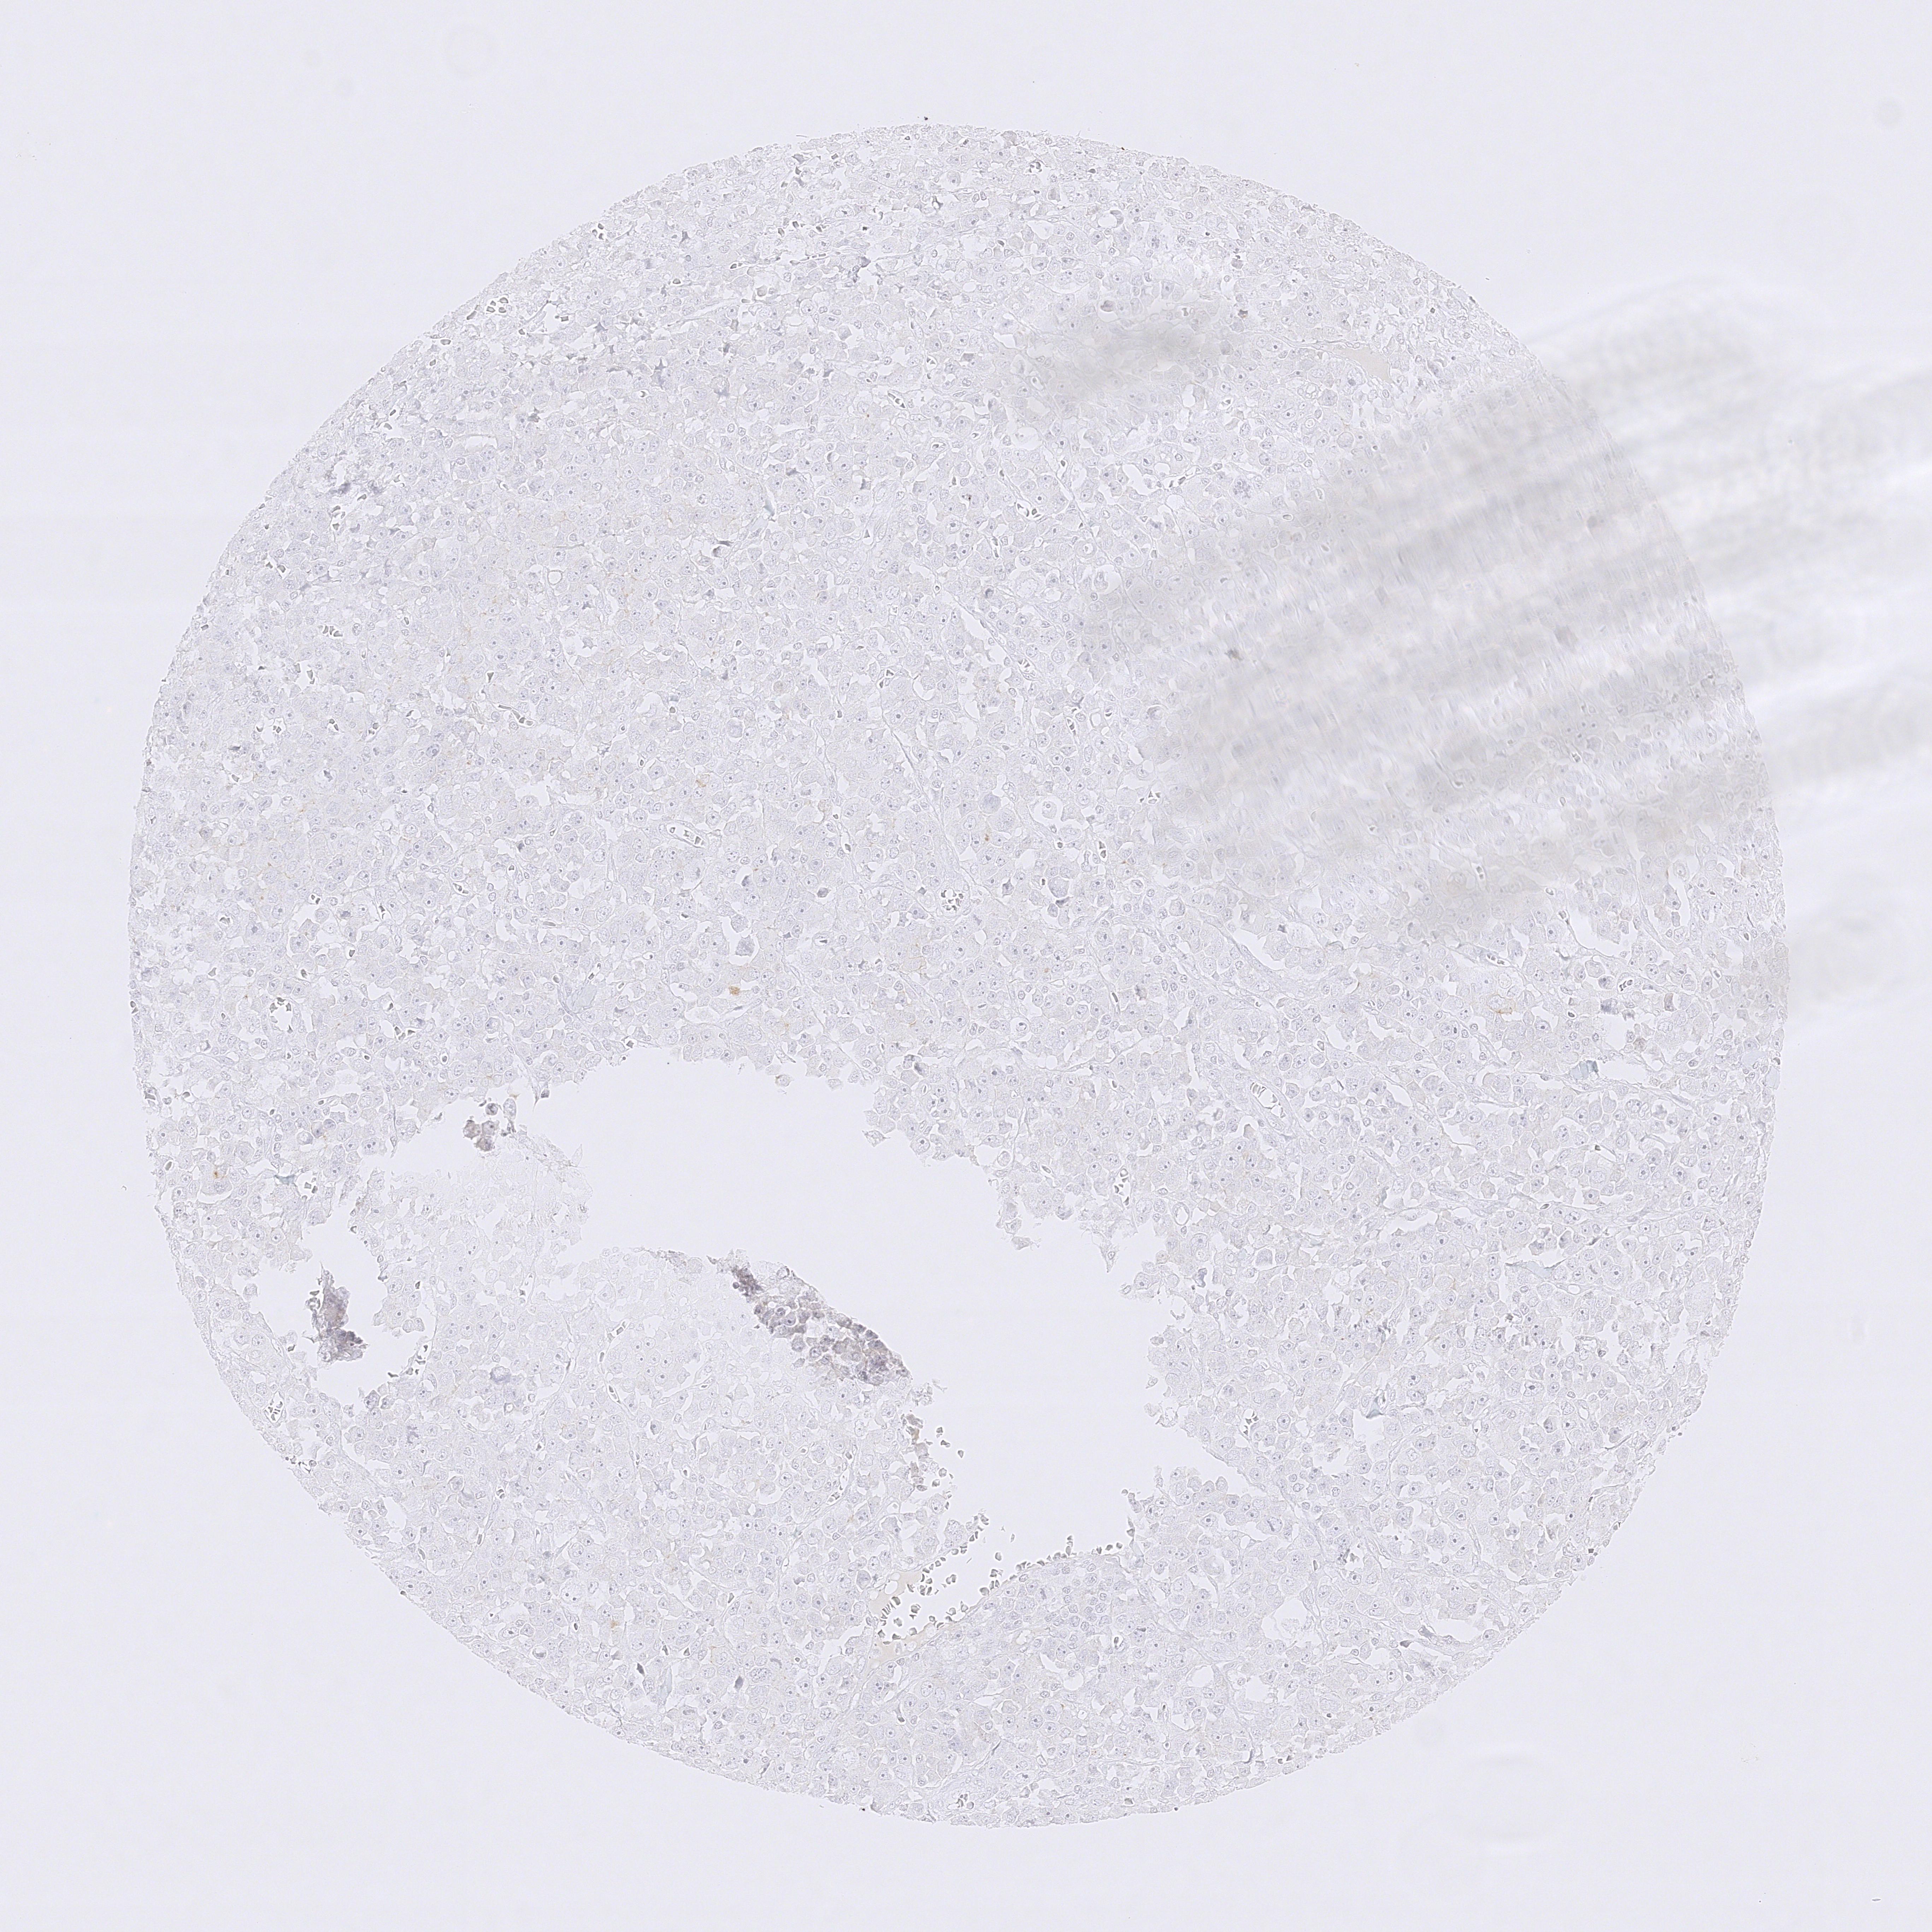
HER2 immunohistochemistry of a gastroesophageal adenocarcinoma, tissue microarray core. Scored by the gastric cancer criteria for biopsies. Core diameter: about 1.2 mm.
Negative for HER2 by immunohistochemistry (score 0).